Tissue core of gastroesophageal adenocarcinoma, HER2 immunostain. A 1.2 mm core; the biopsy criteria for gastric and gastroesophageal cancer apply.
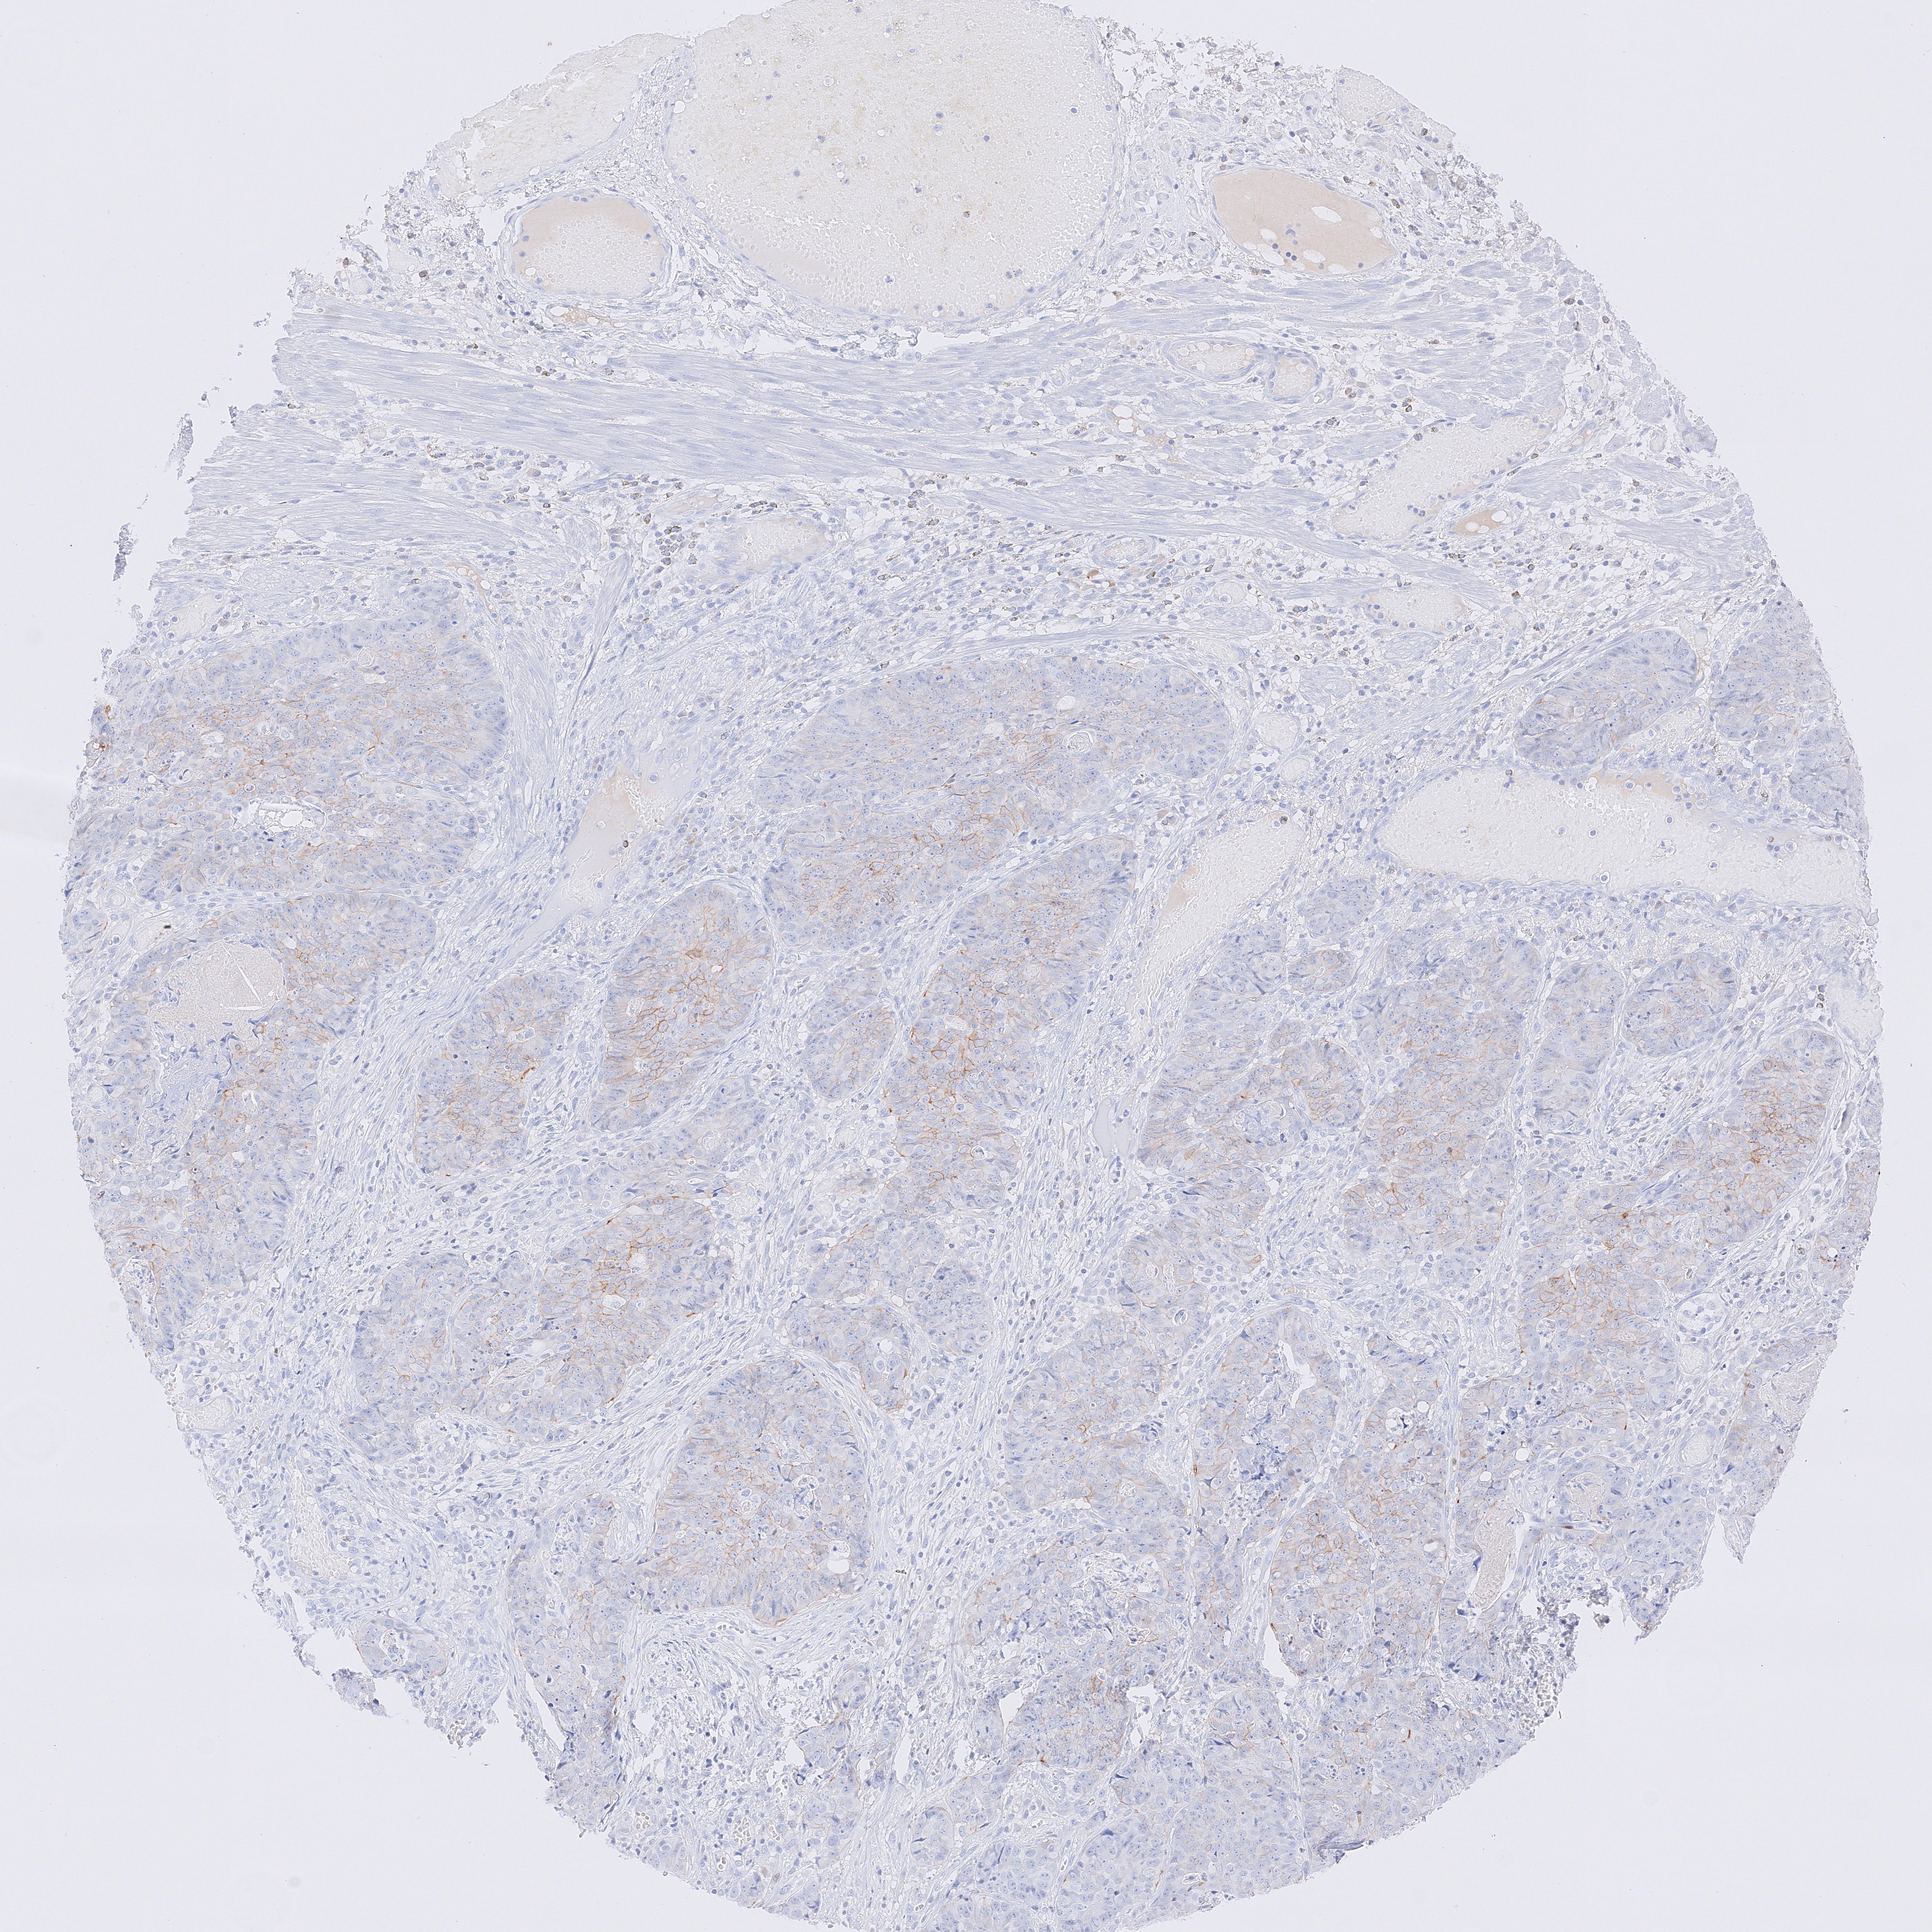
HER2 status: negative.